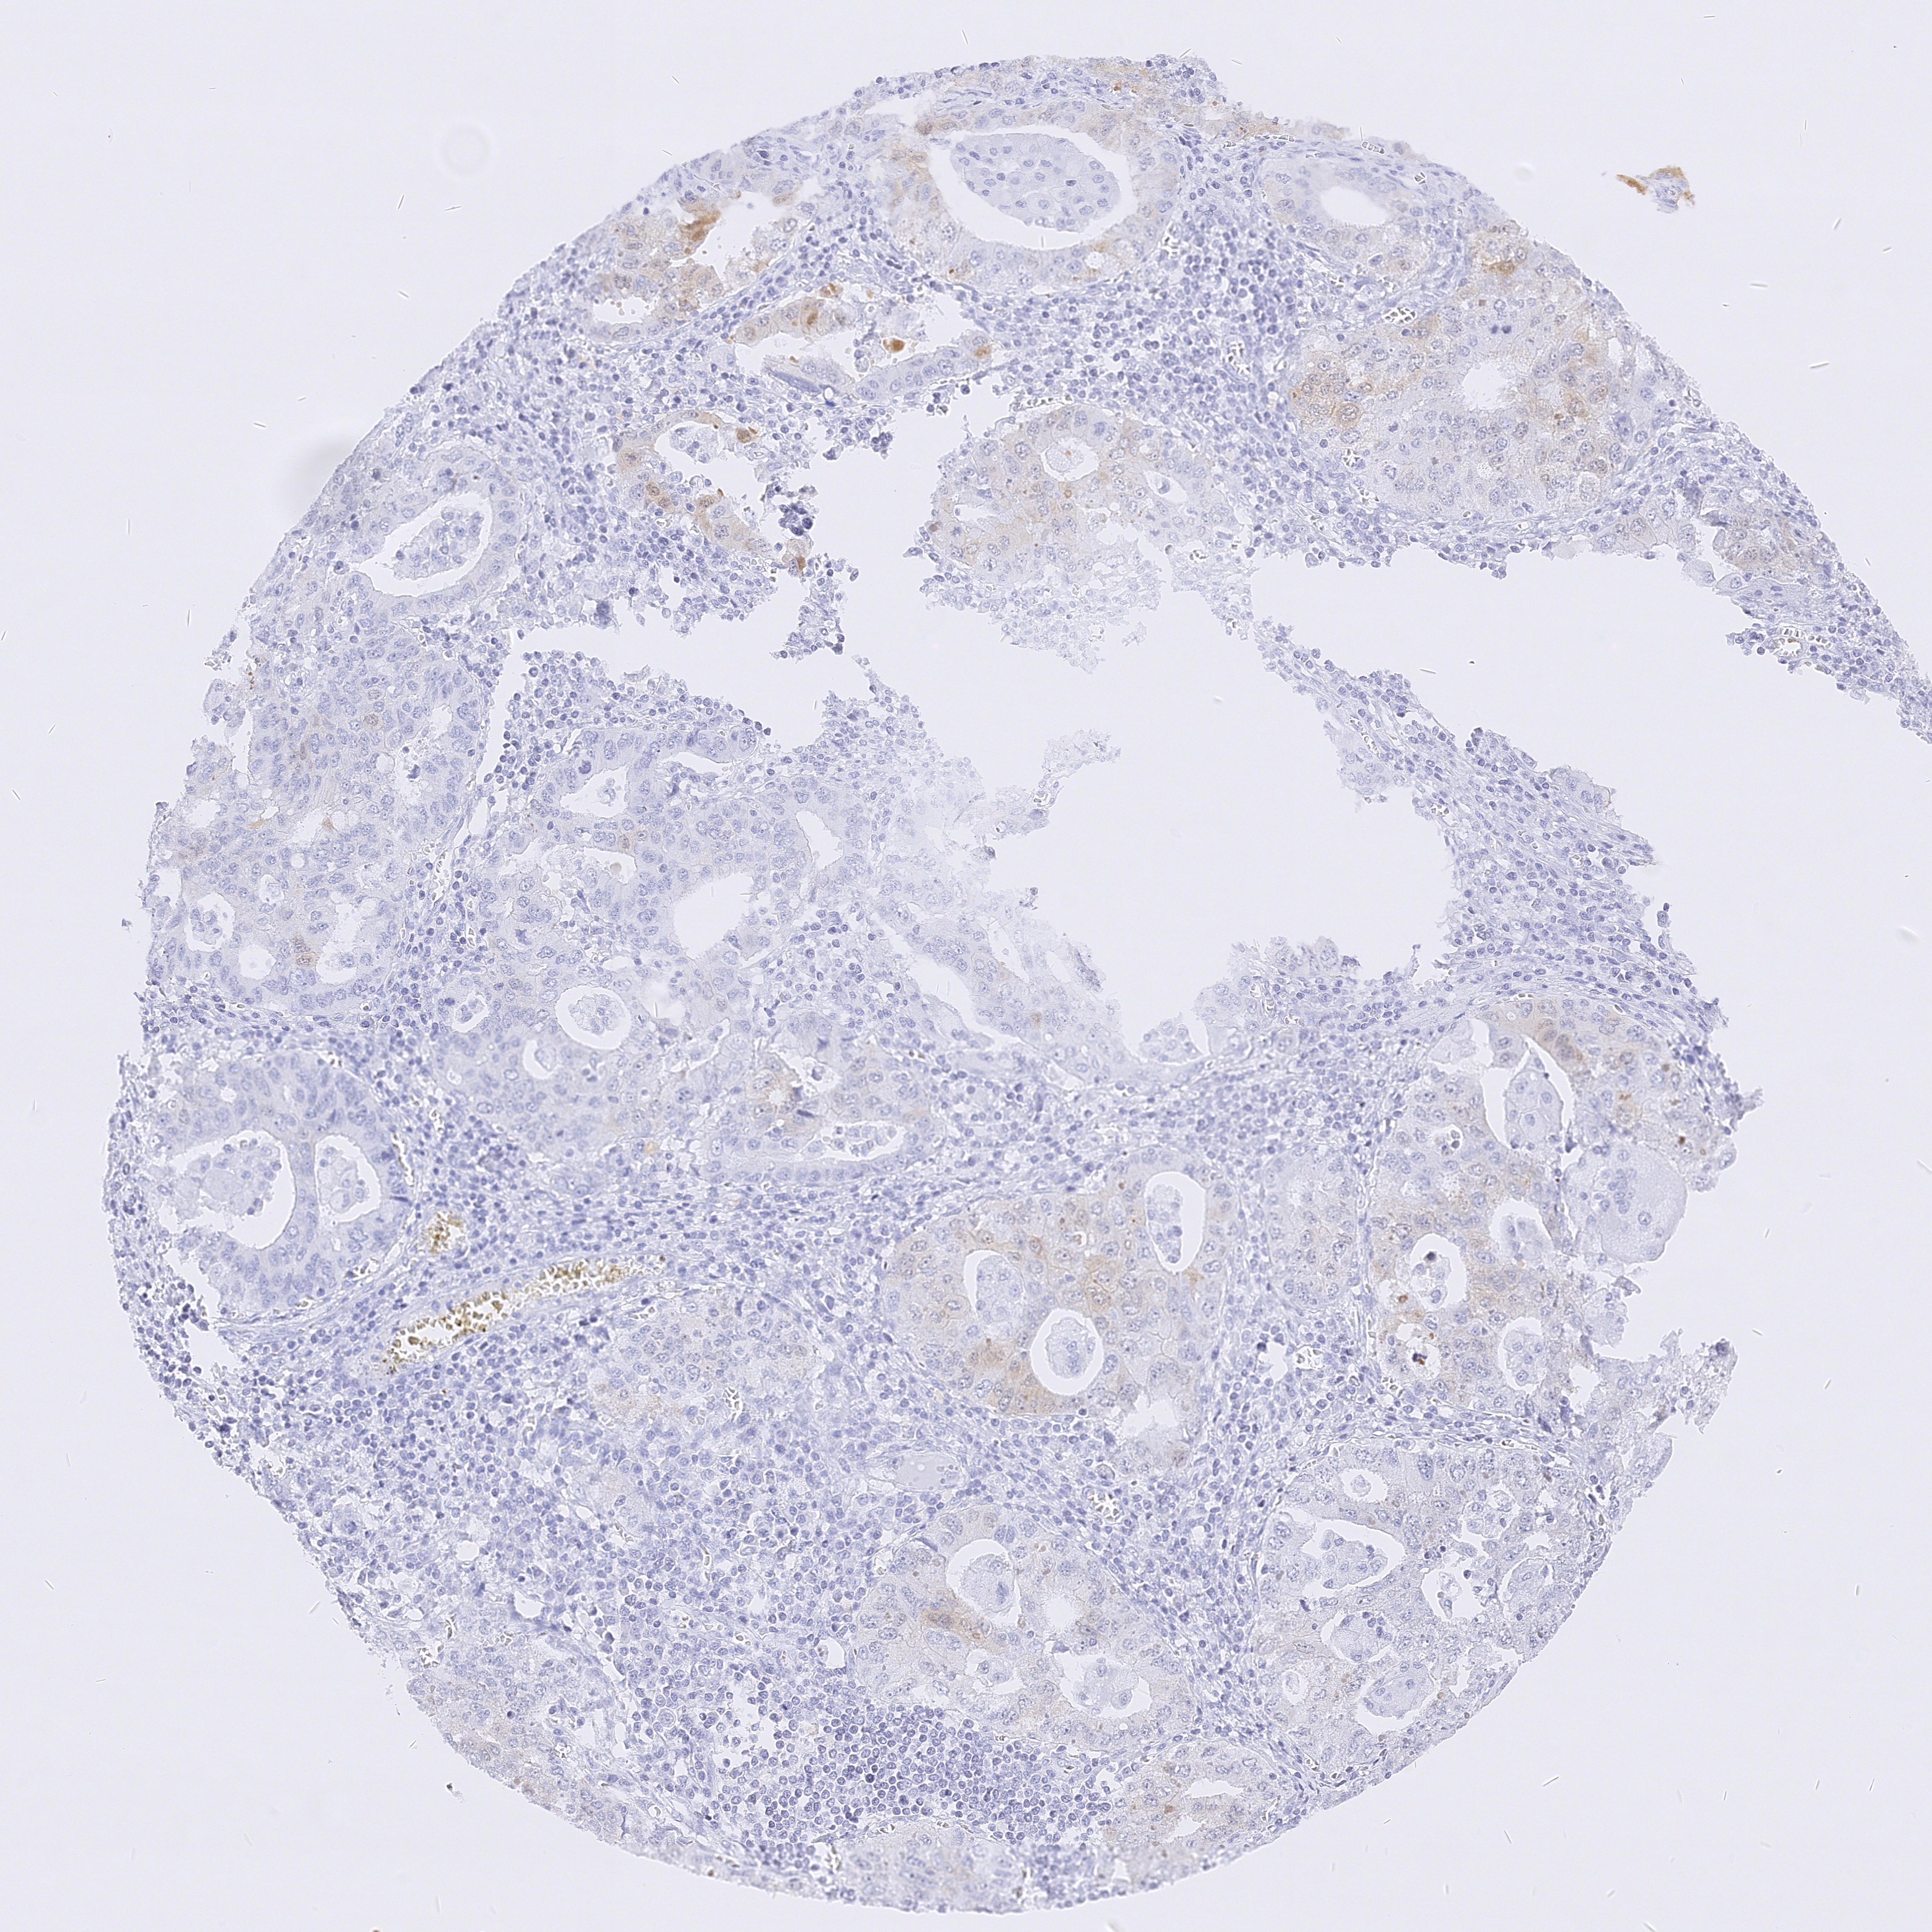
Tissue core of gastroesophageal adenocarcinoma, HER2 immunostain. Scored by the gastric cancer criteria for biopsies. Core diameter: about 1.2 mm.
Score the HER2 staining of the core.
IHC score 0, negative.